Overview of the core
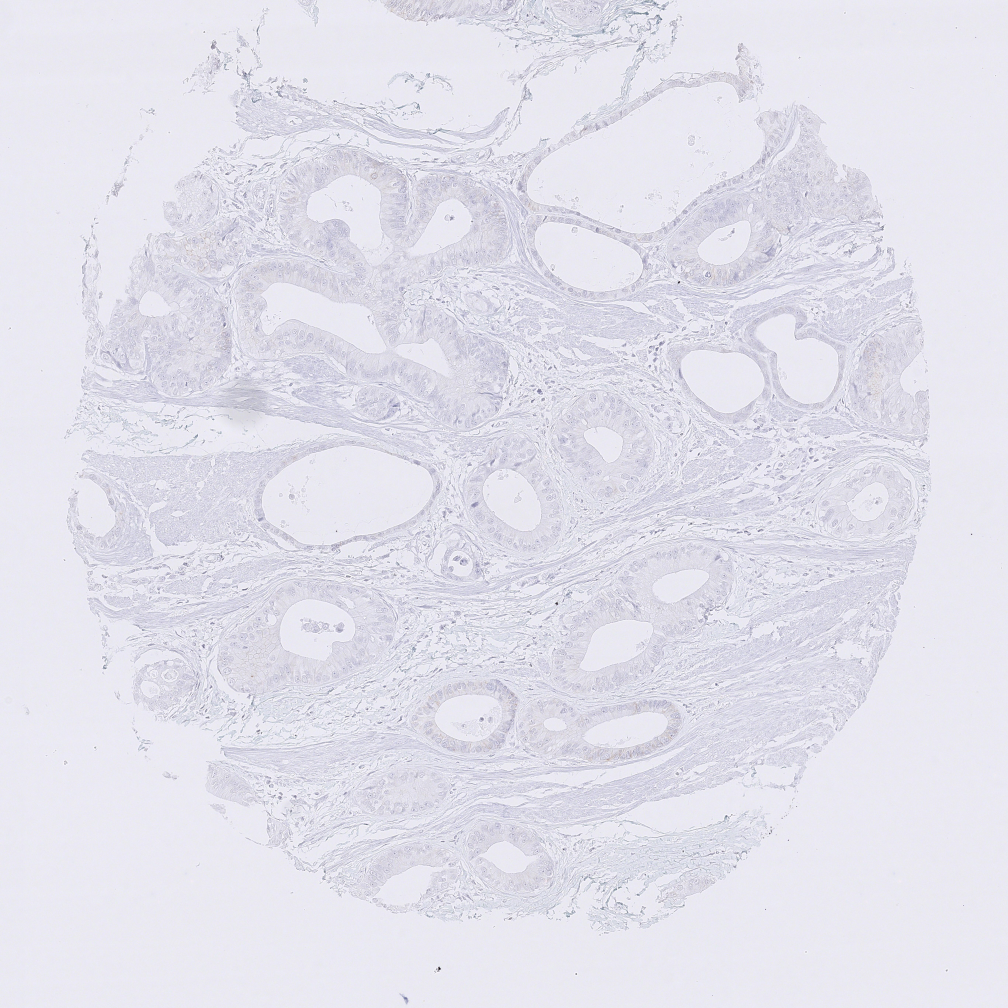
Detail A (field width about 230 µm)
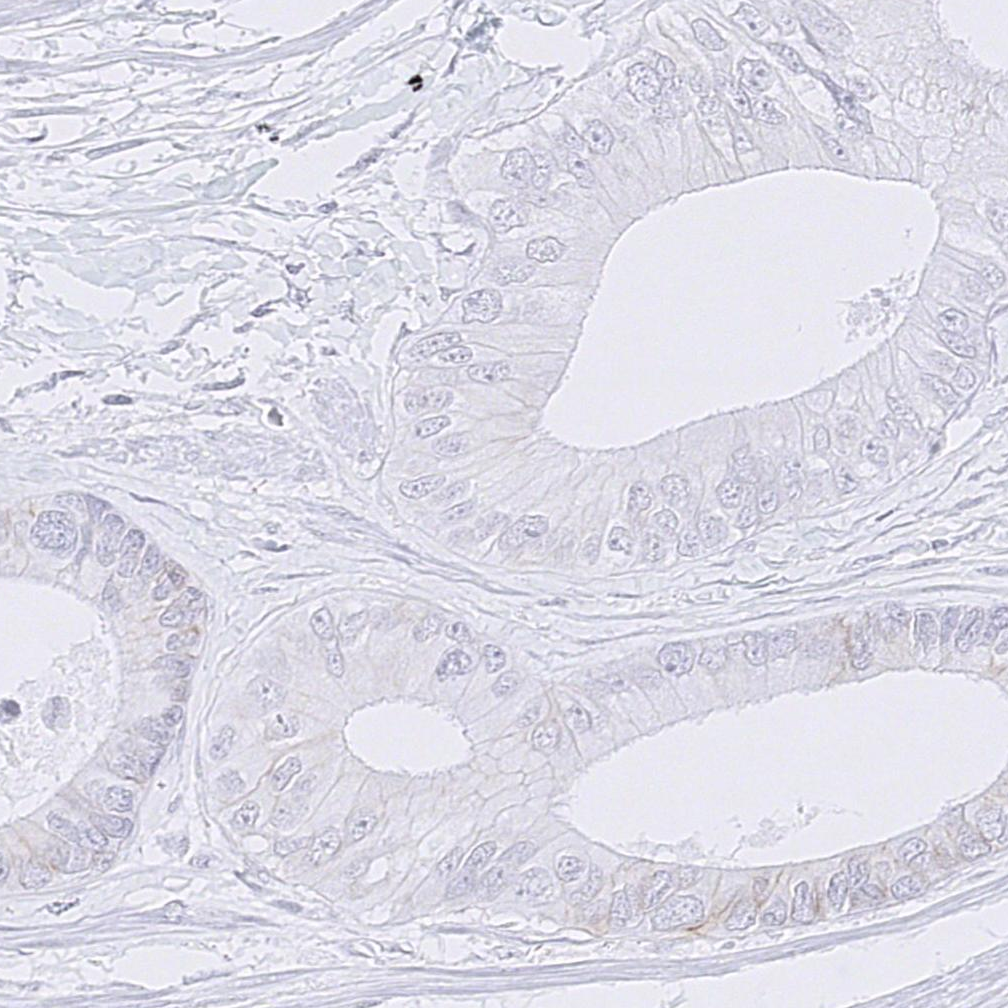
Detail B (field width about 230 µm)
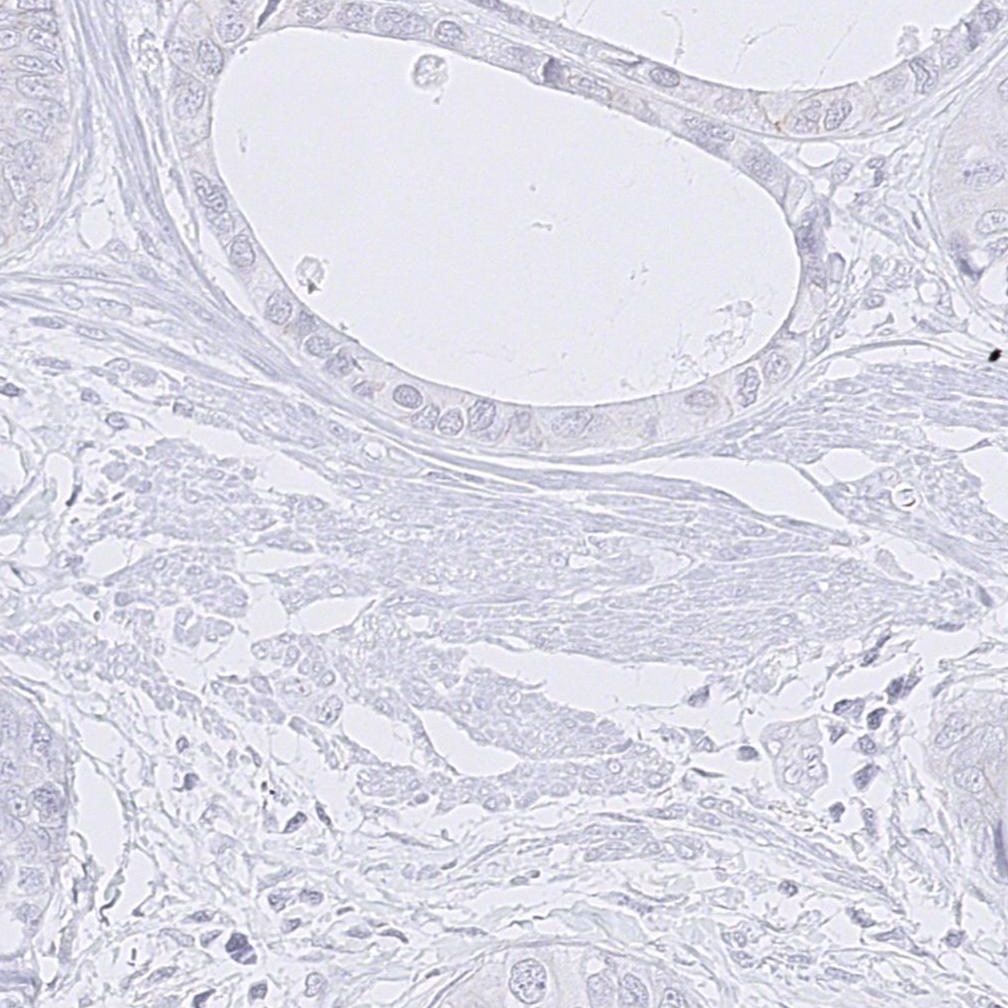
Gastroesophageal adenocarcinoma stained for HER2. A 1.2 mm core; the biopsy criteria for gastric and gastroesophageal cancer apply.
IHC score: 0
Interpretation: negative